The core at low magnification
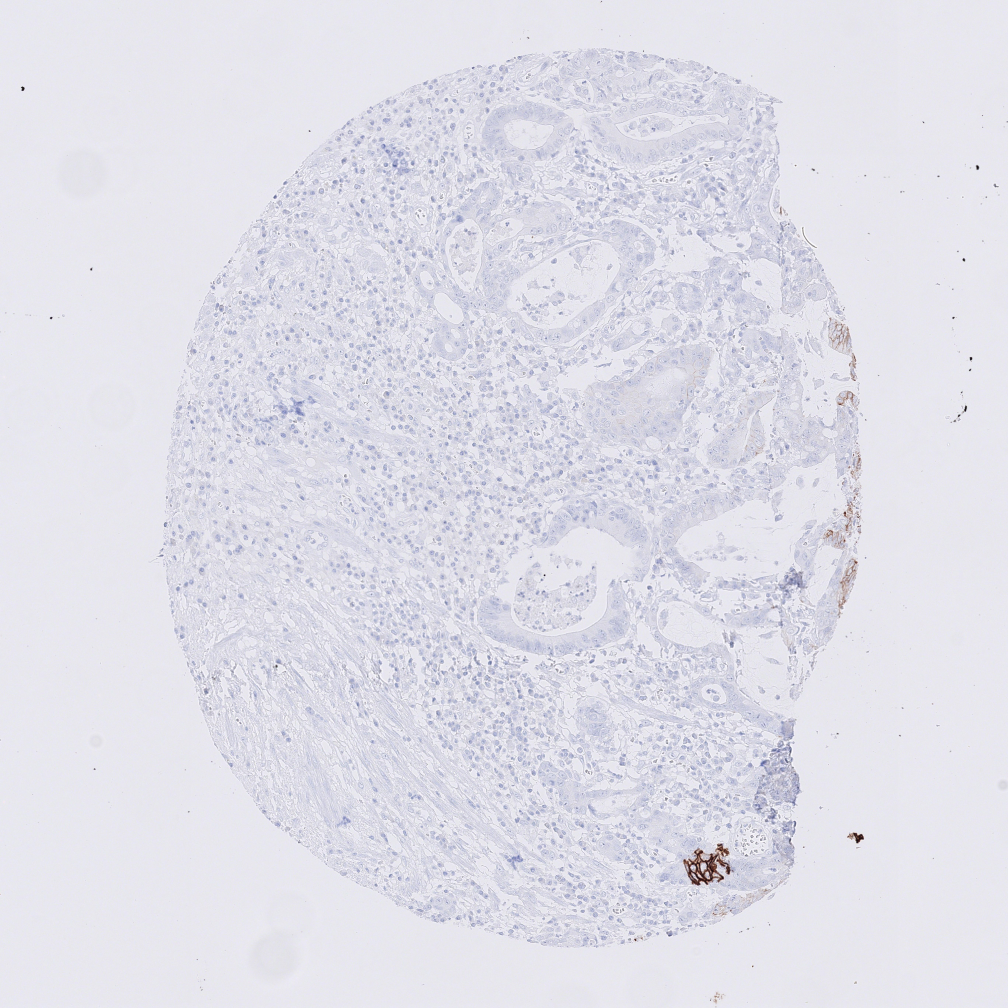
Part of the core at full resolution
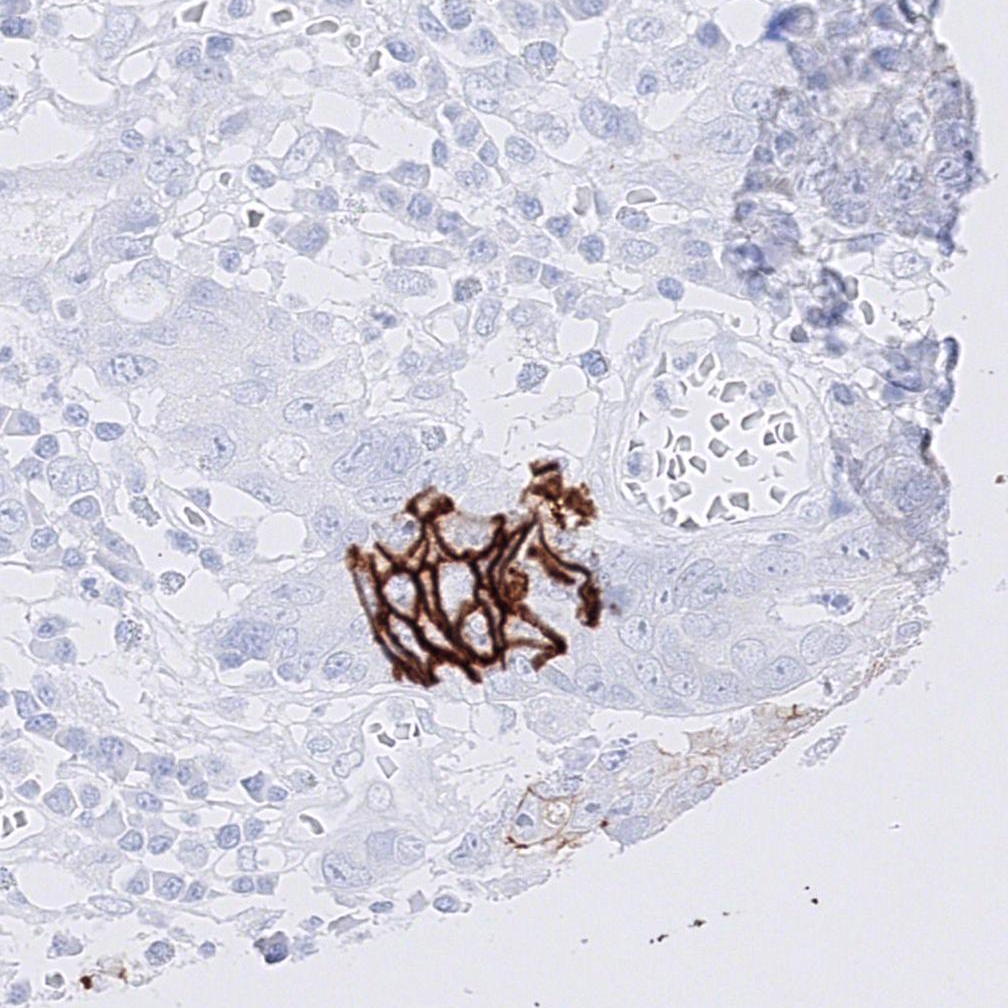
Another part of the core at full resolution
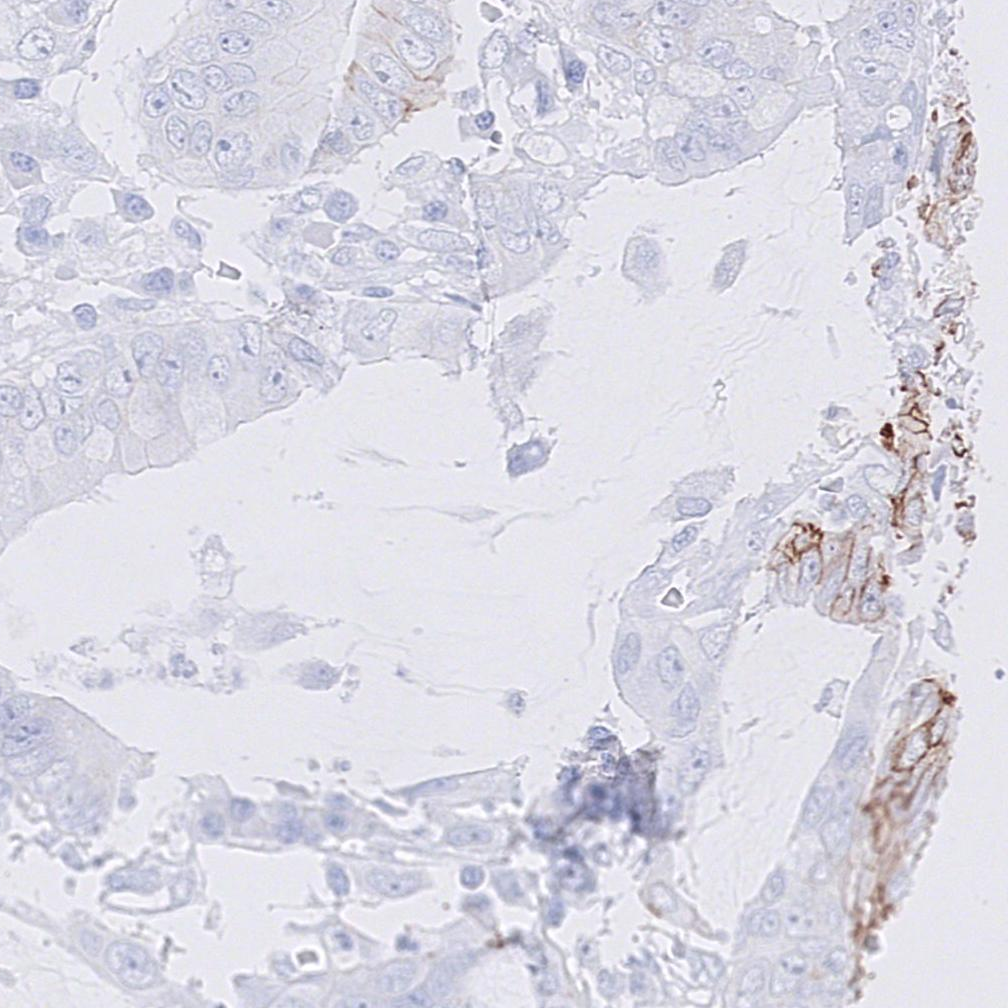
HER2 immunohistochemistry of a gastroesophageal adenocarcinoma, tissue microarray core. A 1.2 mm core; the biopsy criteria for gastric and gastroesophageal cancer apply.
HER2 score: 3+
Interpretation: positive